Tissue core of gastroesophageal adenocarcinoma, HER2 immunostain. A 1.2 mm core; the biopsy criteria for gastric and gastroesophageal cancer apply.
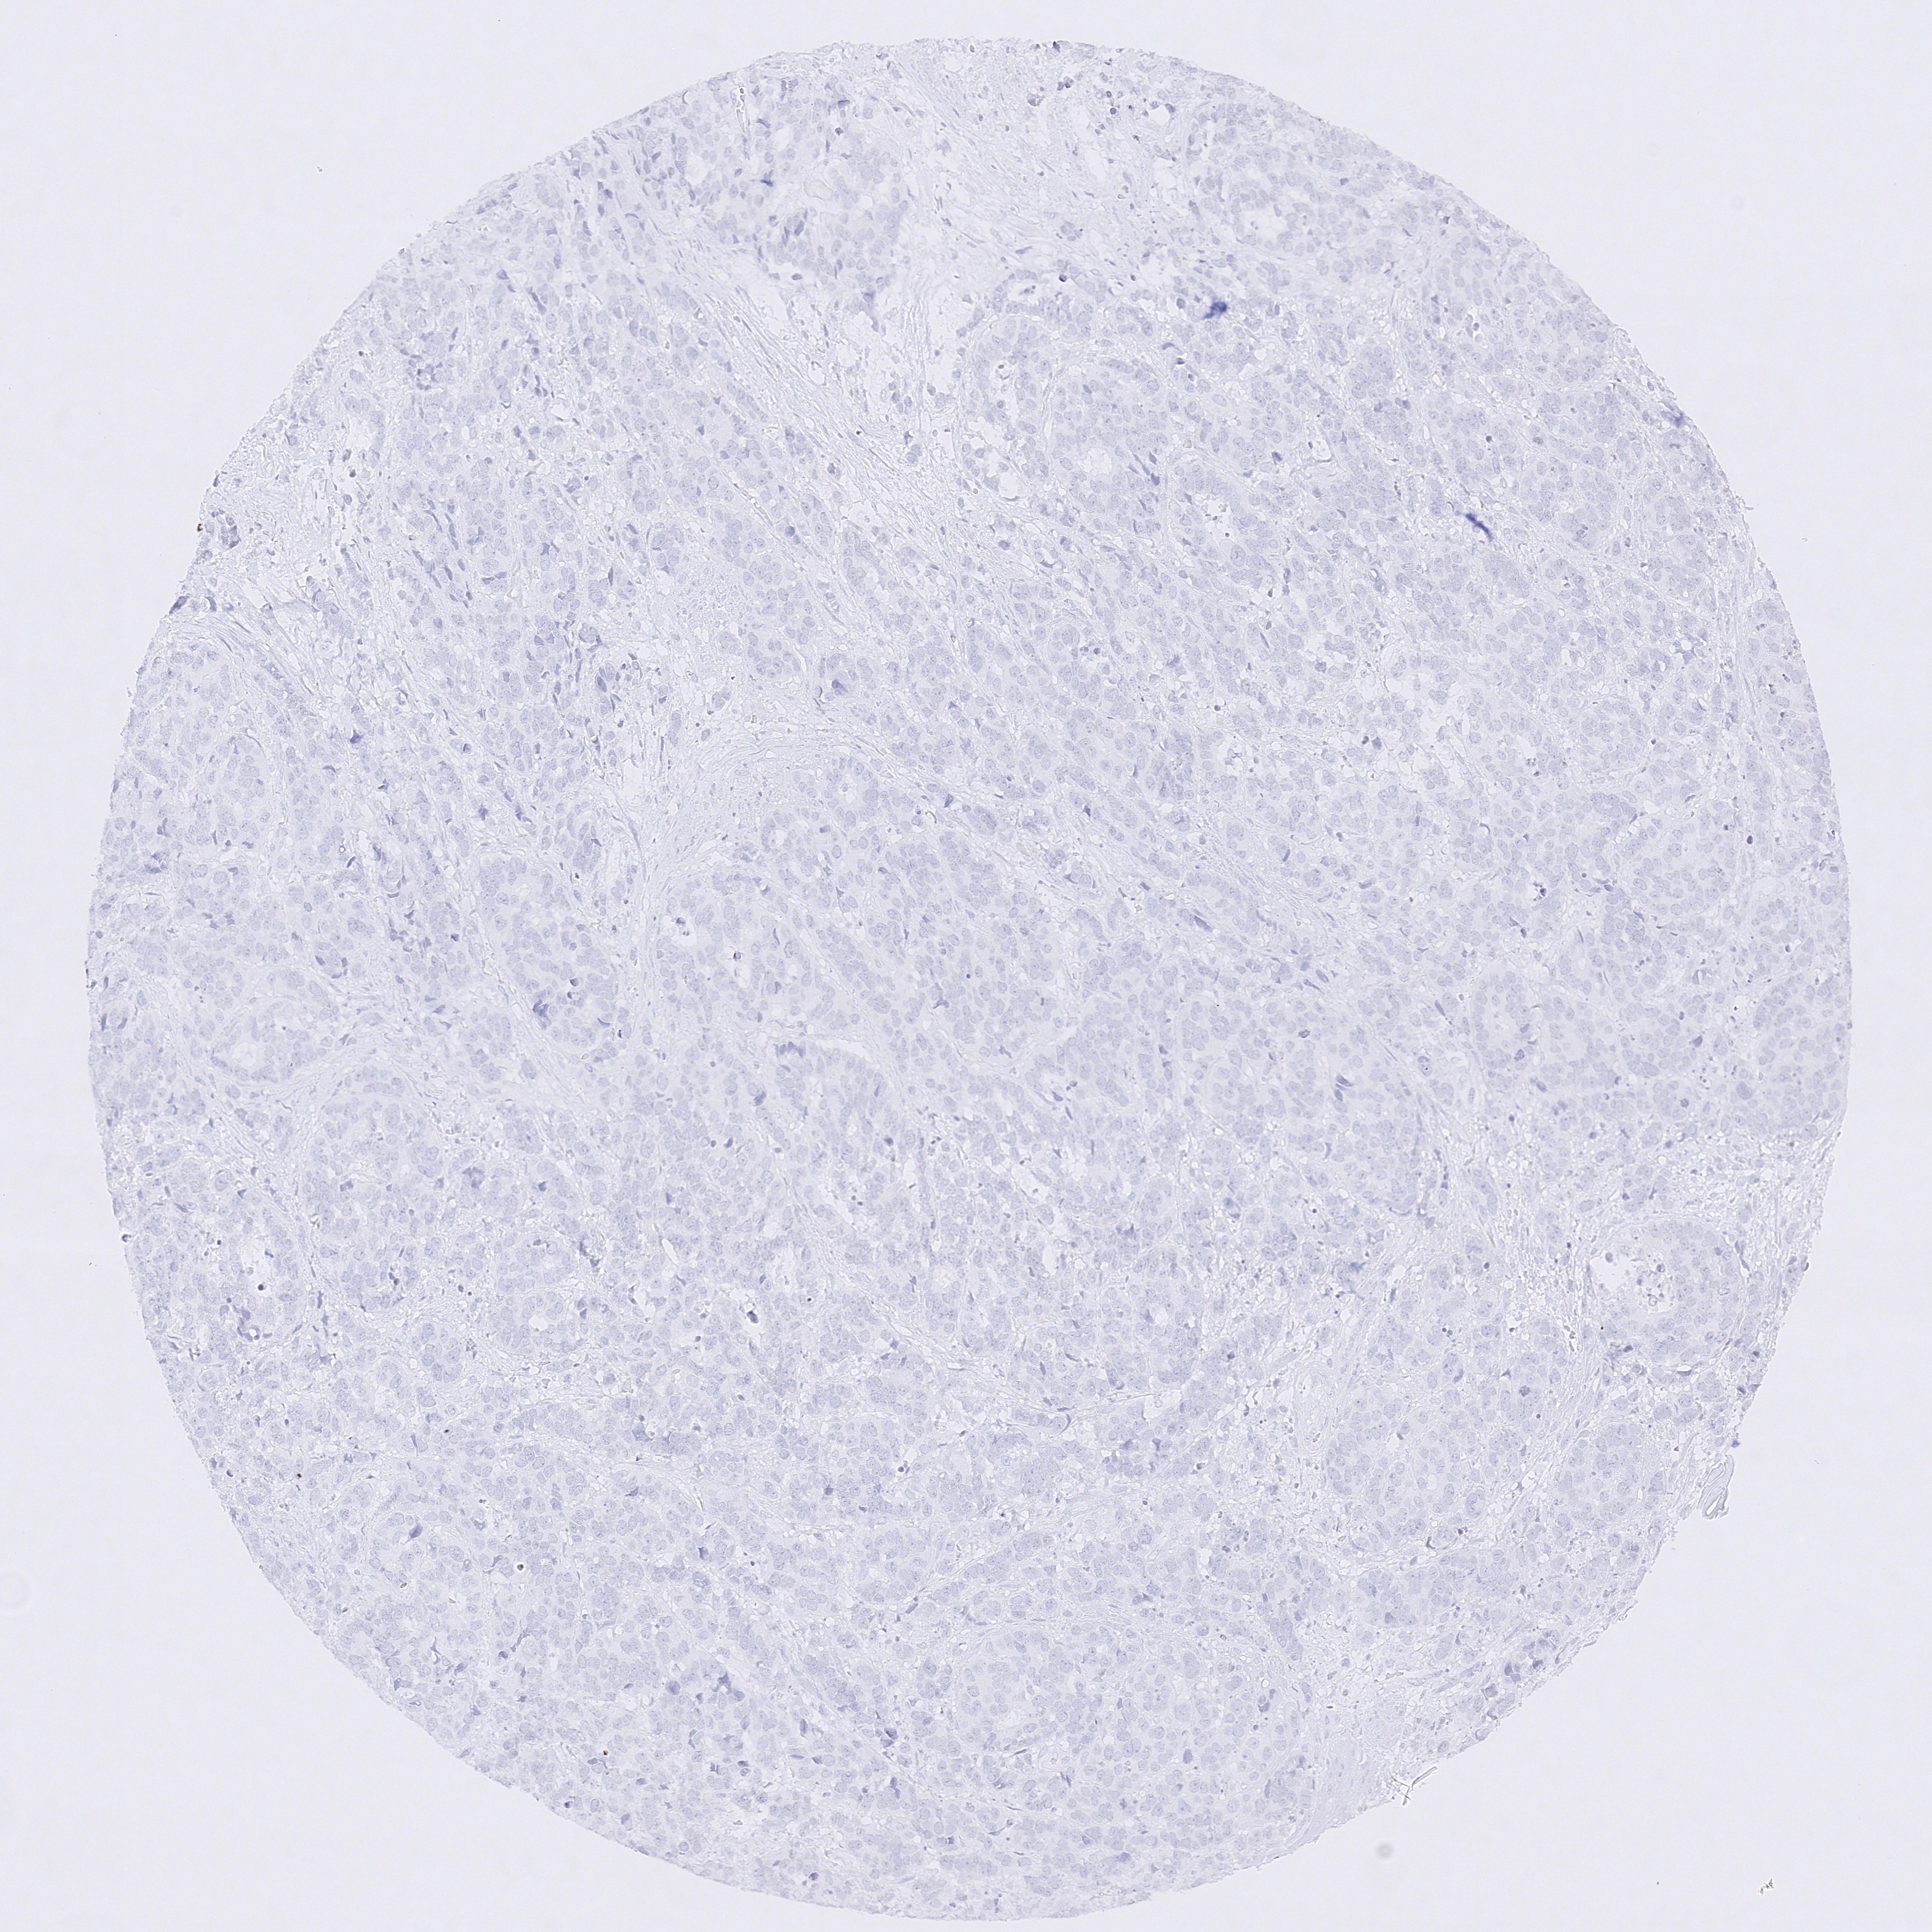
IHC score: 0
Interpretation: negative